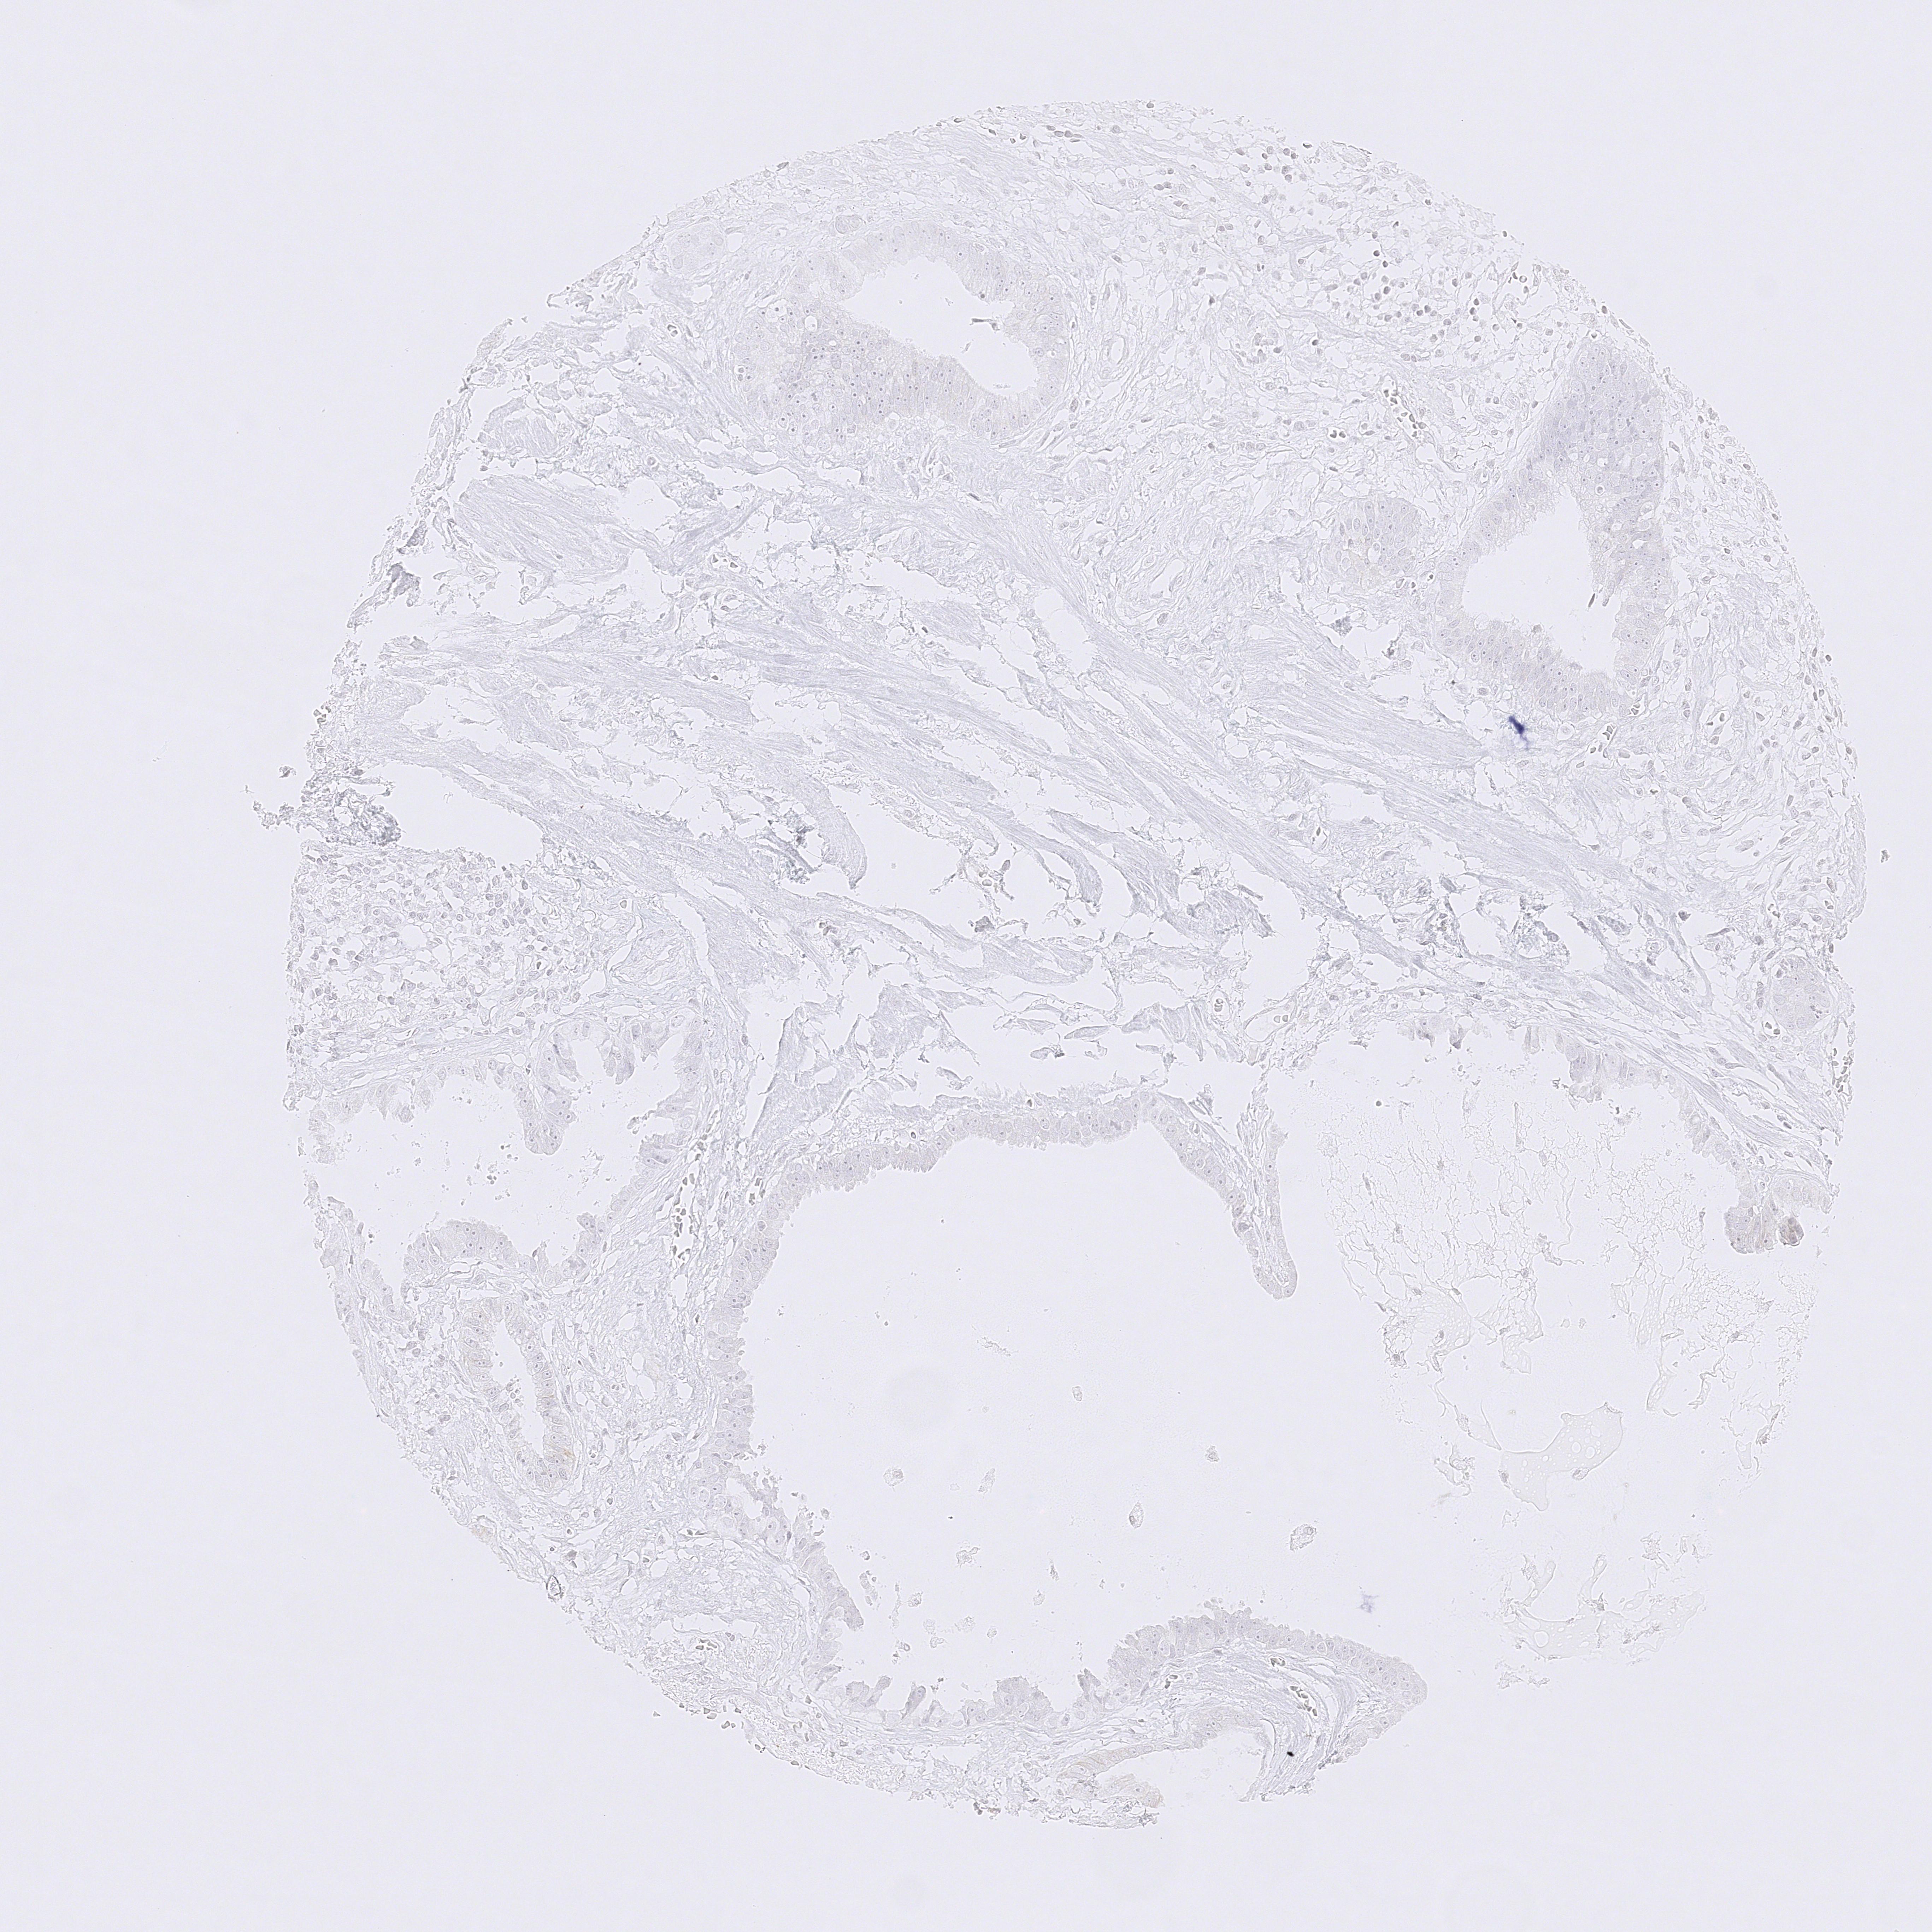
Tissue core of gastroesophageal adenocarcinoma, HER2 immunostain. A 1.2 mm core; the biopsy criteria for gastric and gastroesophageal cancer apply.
HER2 IHC score: 0
Interpretation: negative